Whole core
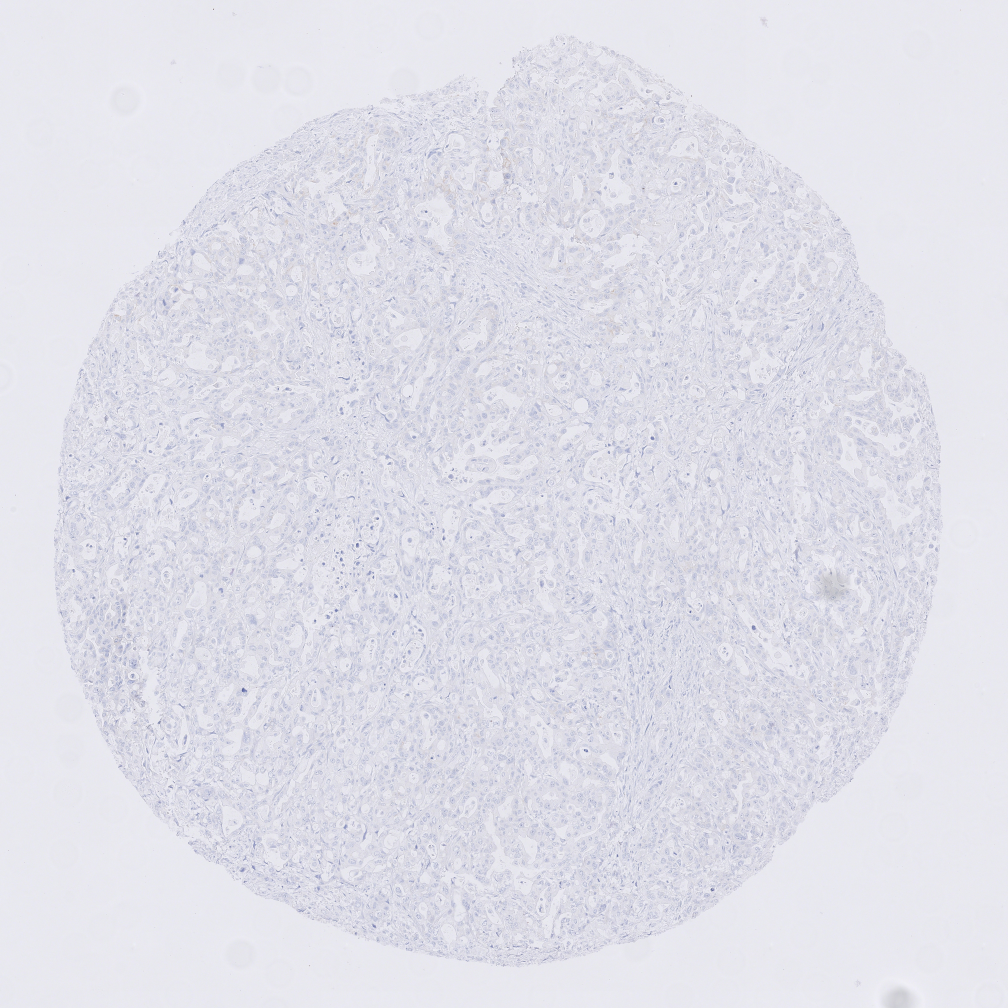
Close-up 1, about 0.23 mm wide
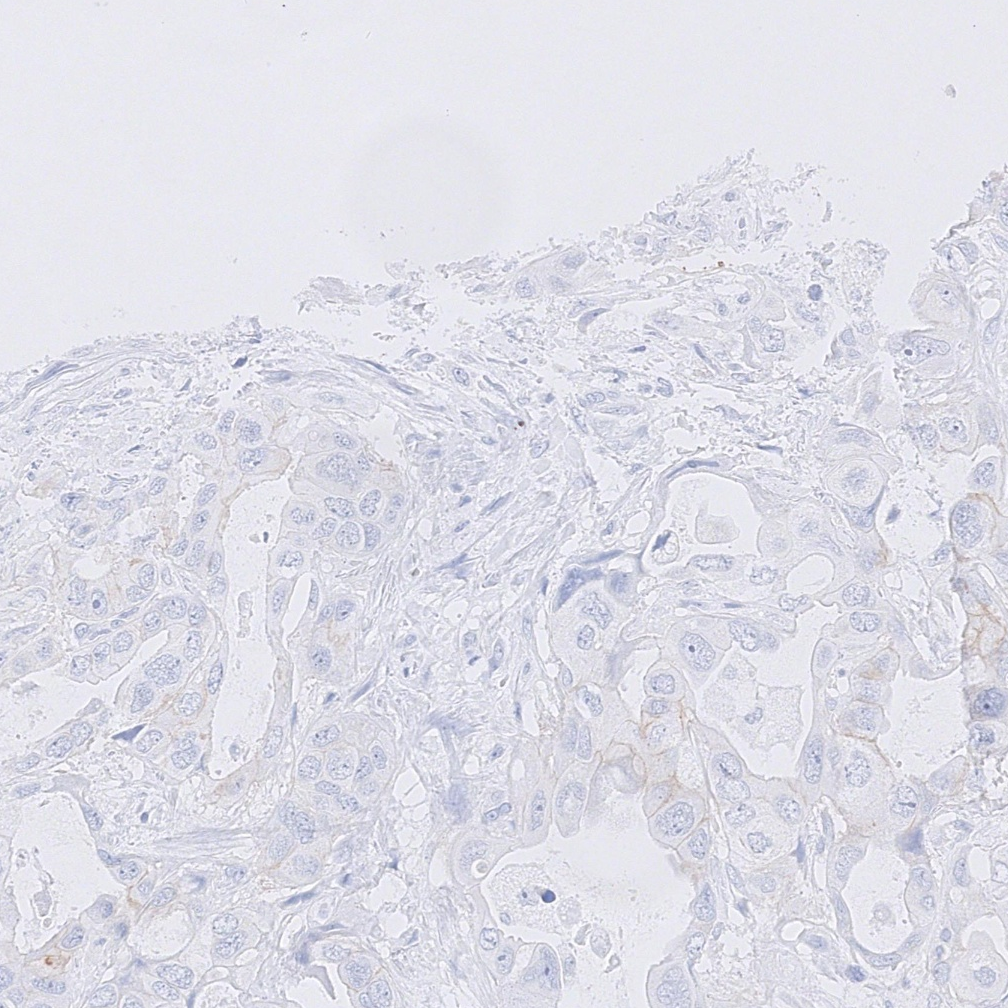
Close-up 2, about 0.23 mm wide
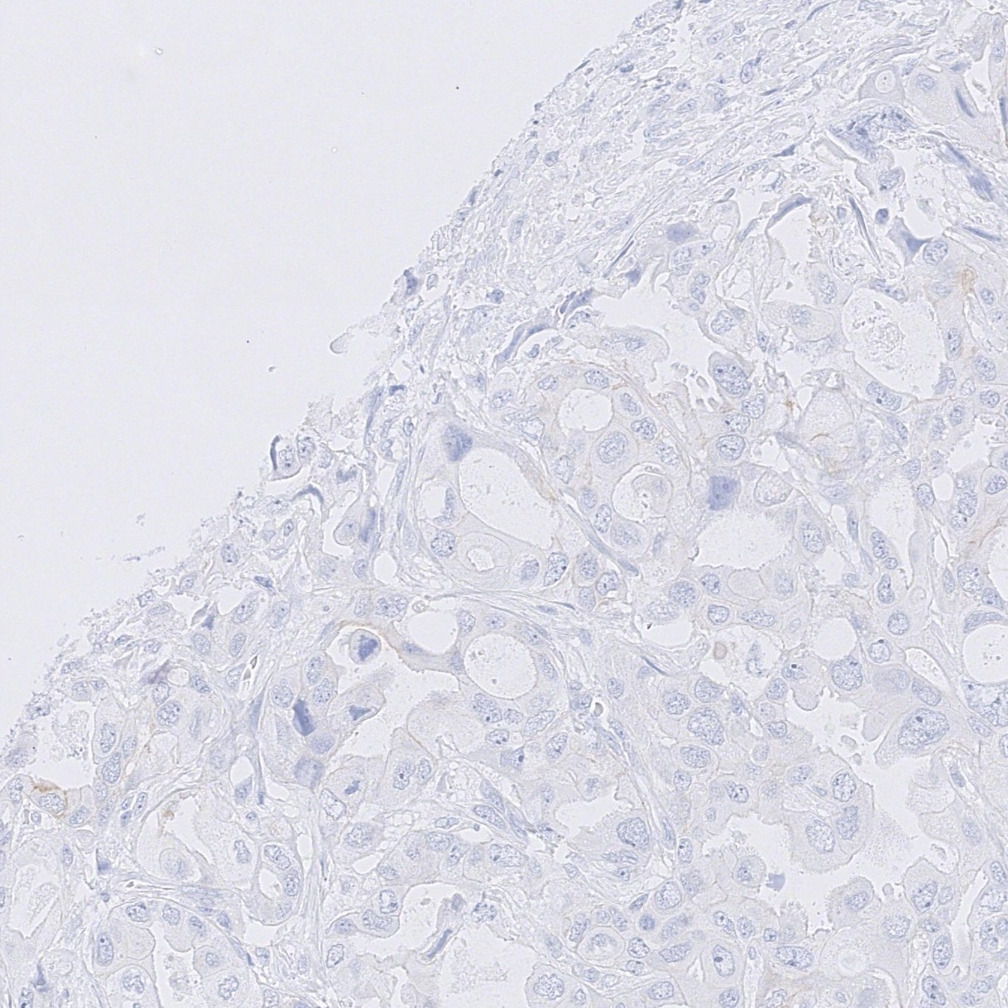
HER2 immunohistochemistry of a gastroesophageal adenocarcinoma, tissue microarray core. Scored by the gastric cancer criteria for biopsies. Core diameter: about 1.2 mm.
HER2 status: negative